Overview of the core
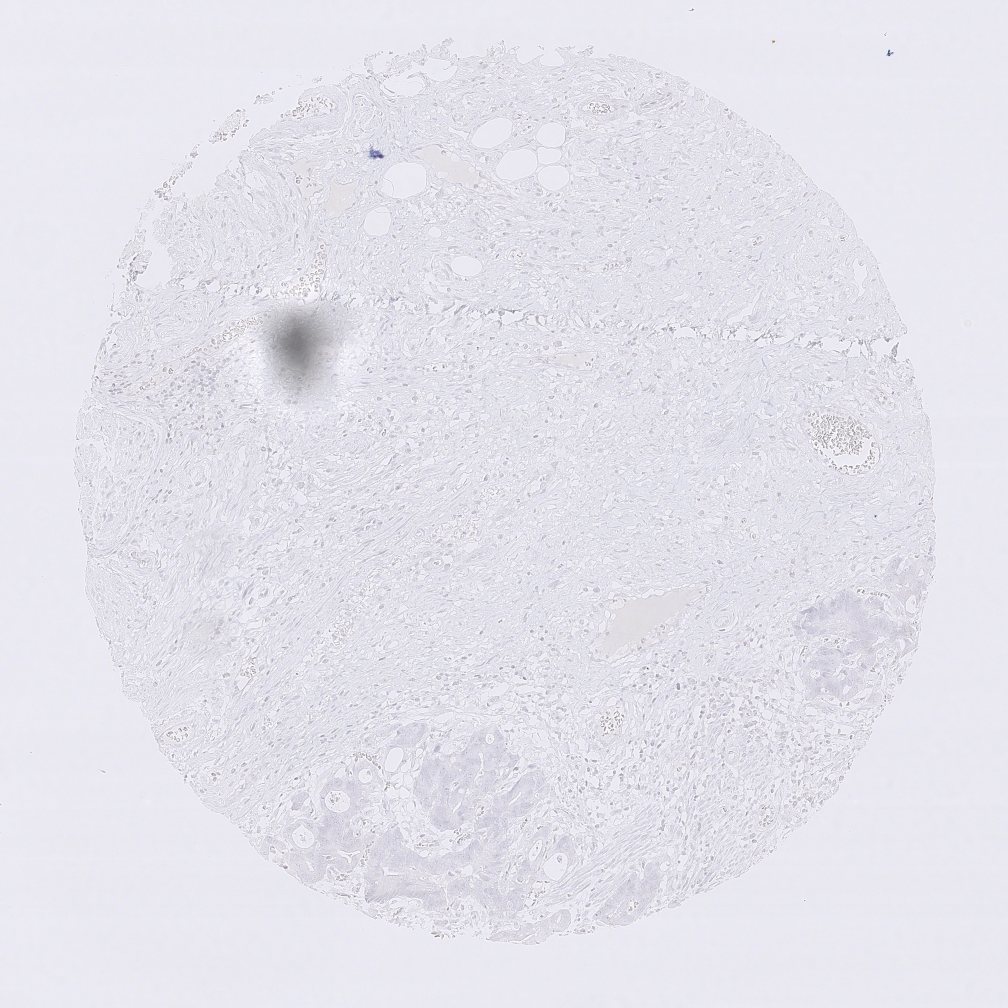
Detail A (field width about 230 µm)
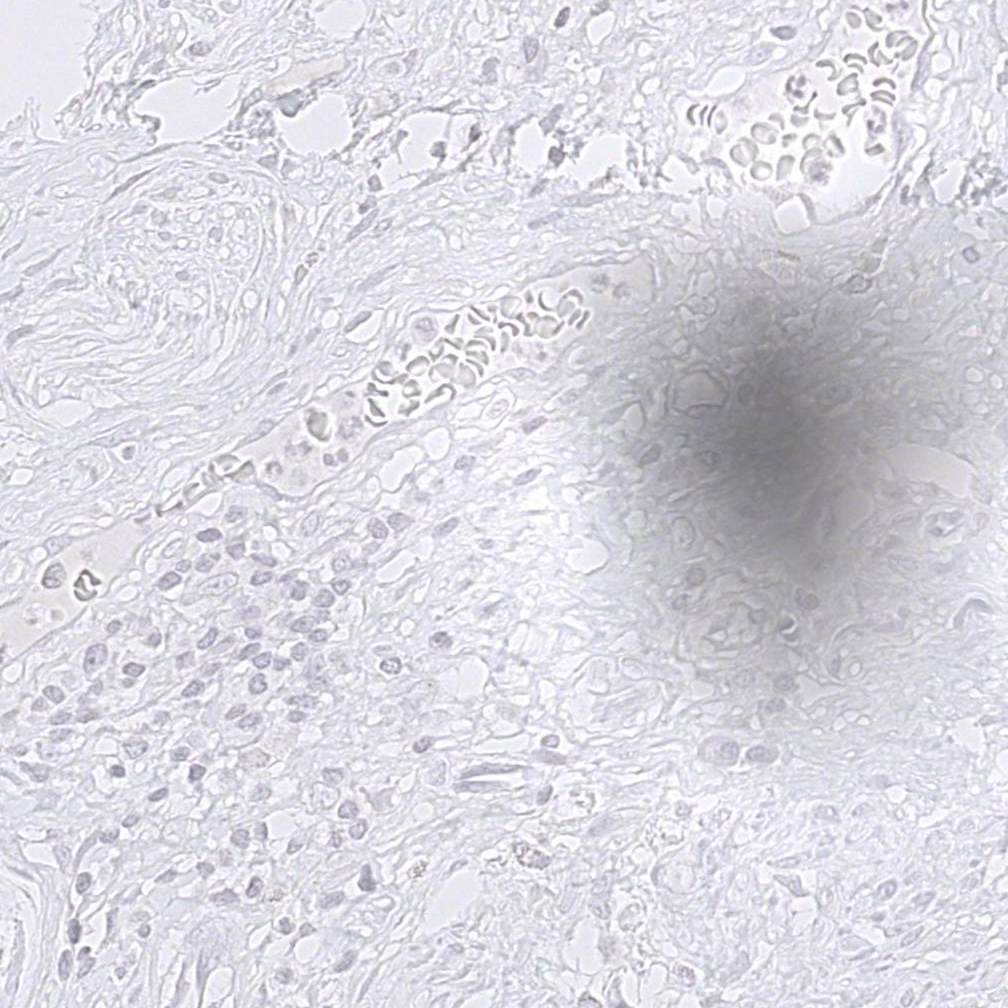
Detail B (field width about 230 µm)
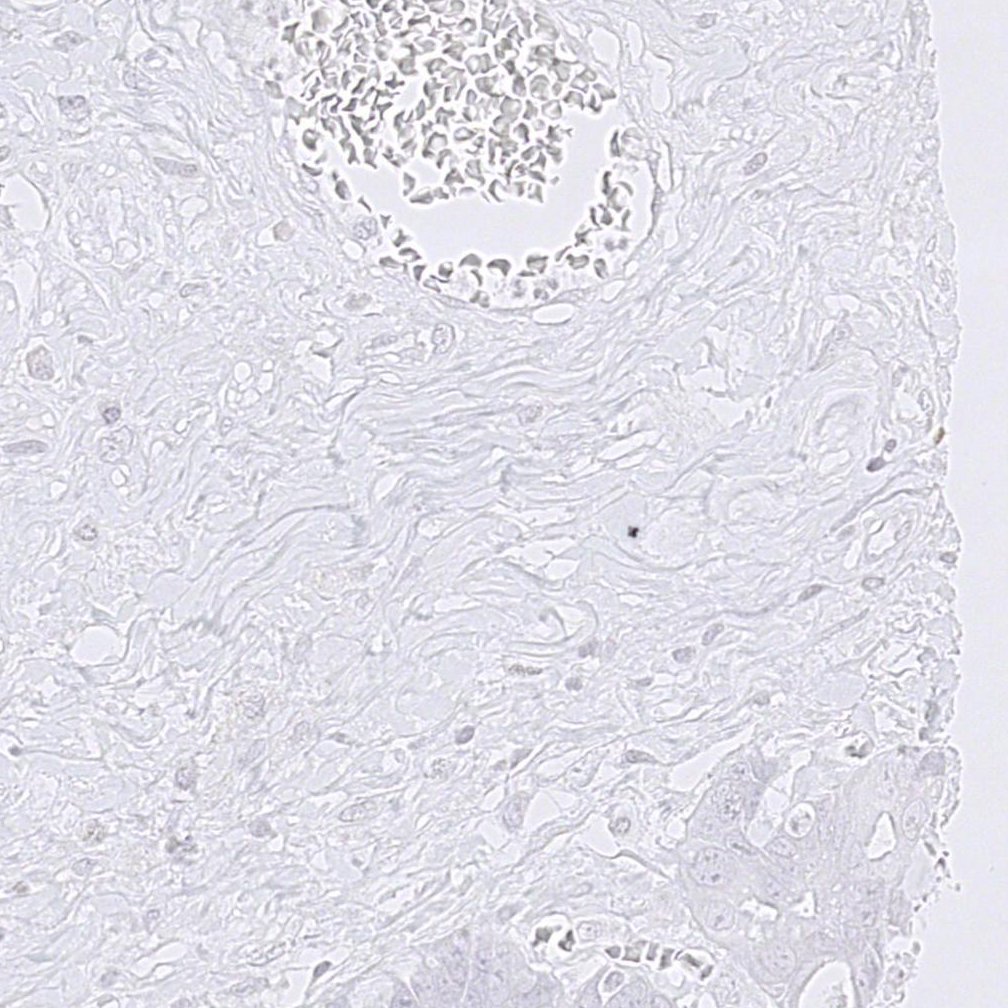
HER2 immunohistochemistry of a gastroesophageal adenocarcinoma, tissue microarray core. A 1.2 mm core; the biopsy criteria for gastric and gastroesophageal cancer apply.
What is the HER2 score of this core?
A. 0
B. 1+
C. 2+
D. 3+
A. 0